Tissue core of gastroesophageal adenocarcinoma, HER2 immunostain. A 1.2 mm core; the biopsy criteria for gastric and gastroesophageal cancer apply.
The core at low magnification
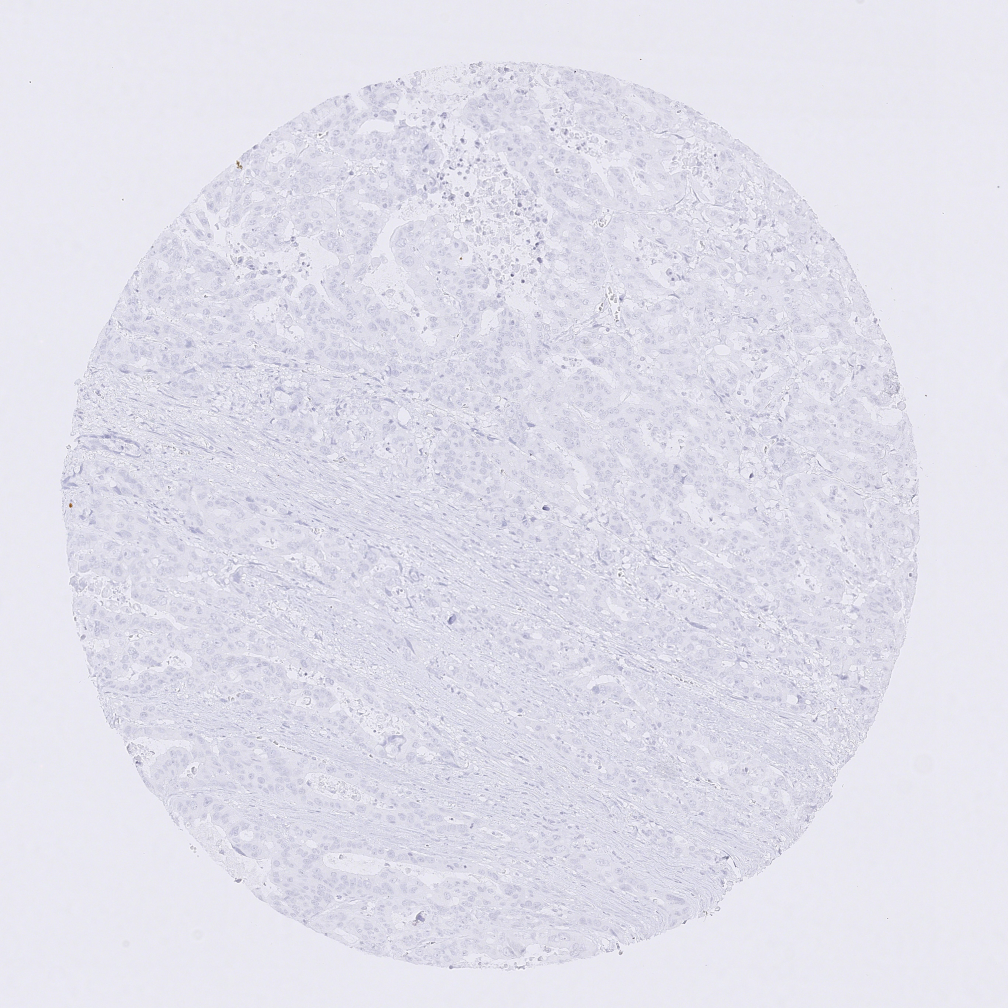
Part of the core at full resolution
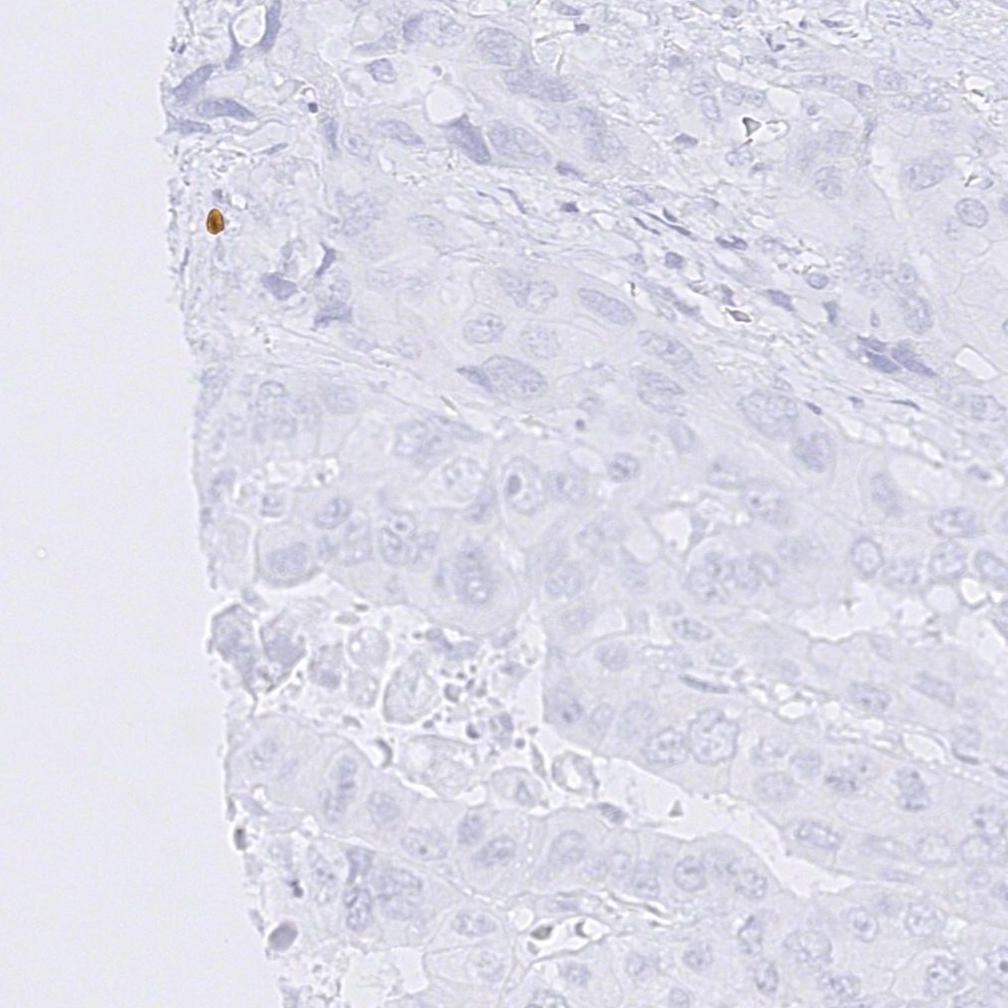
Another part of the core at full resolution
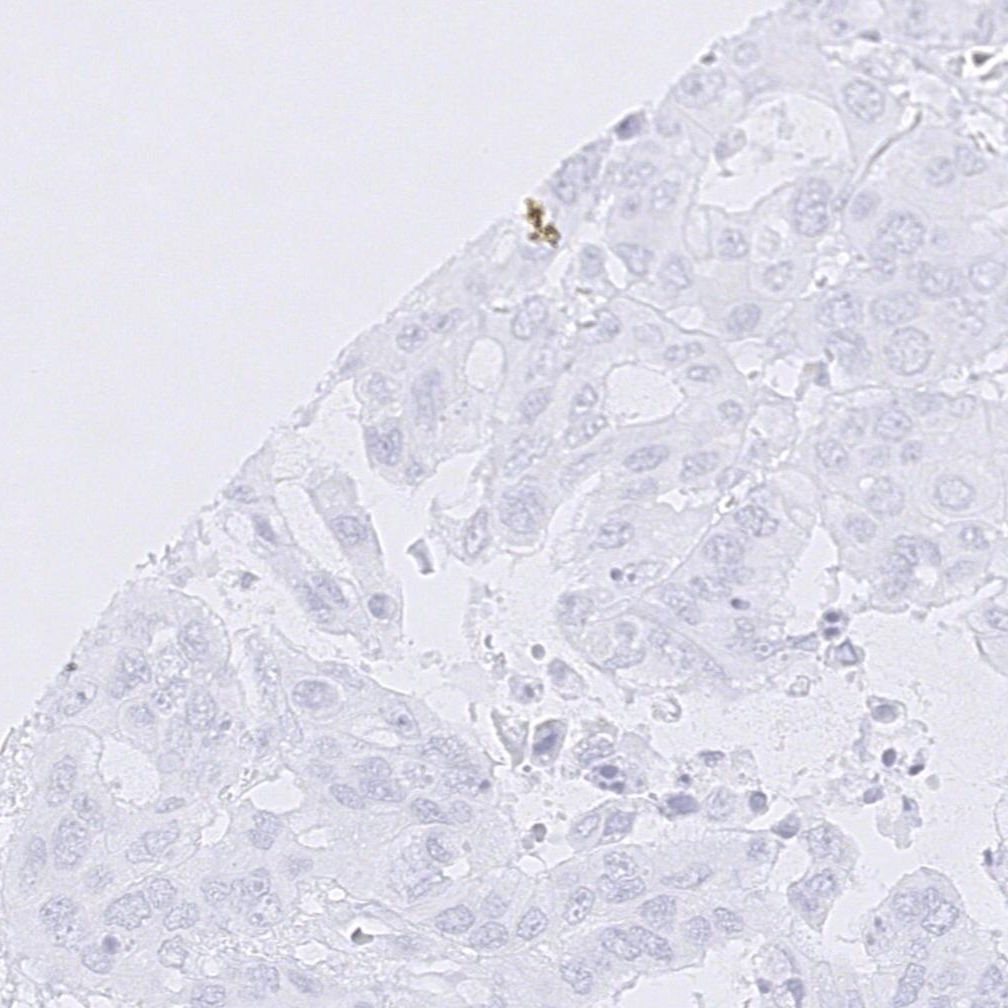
HER2 score: 0
Interpretation: negative